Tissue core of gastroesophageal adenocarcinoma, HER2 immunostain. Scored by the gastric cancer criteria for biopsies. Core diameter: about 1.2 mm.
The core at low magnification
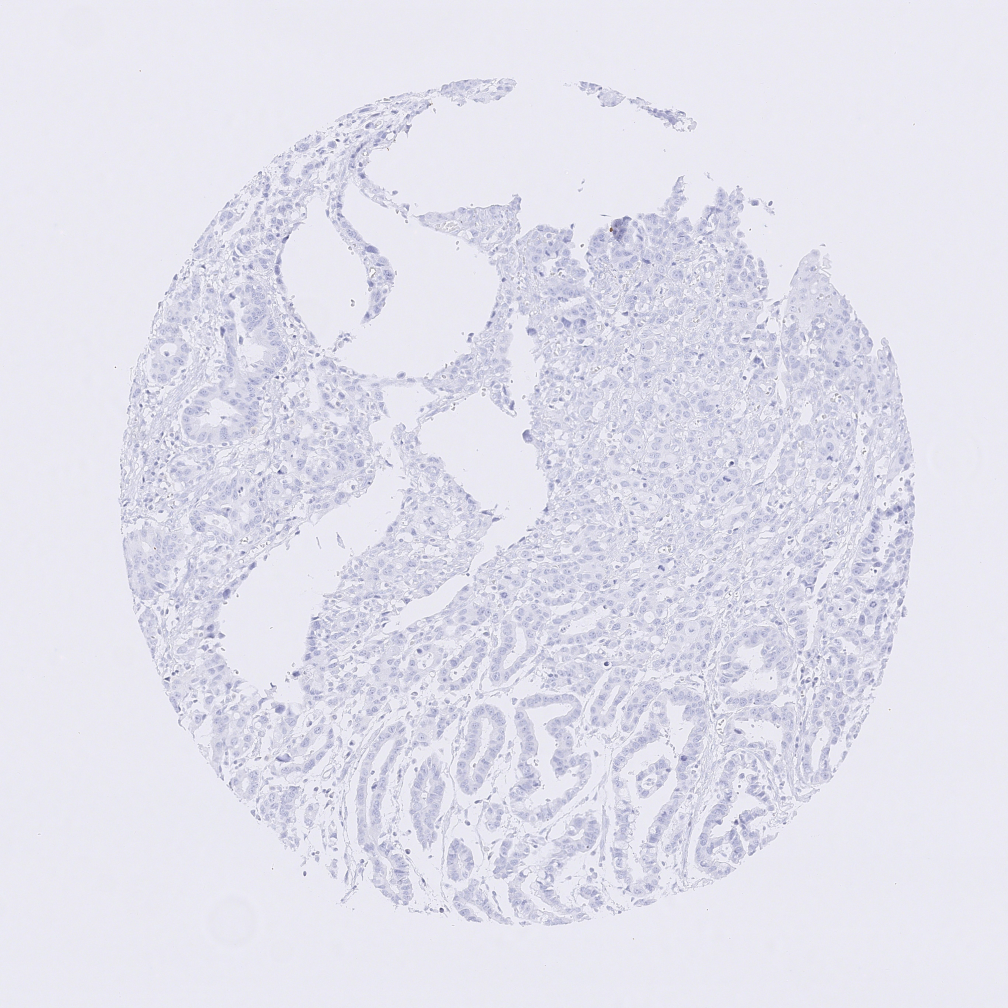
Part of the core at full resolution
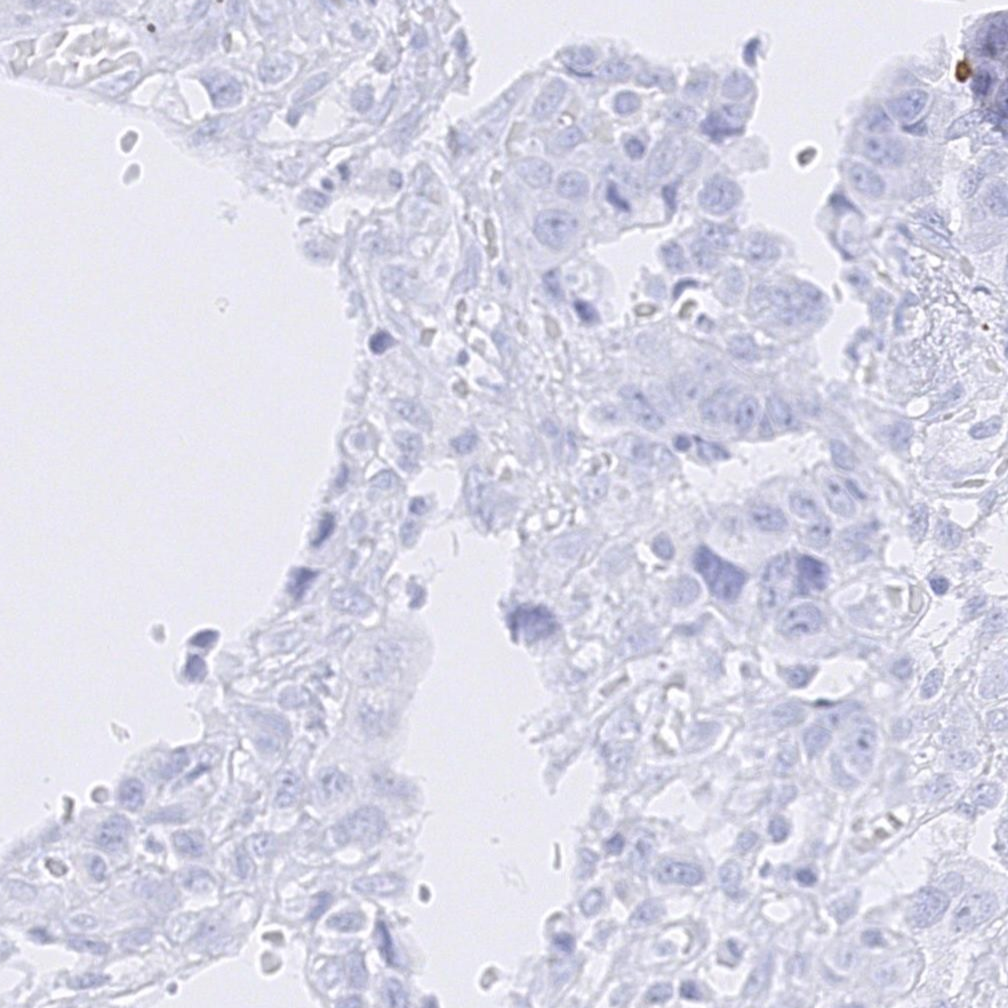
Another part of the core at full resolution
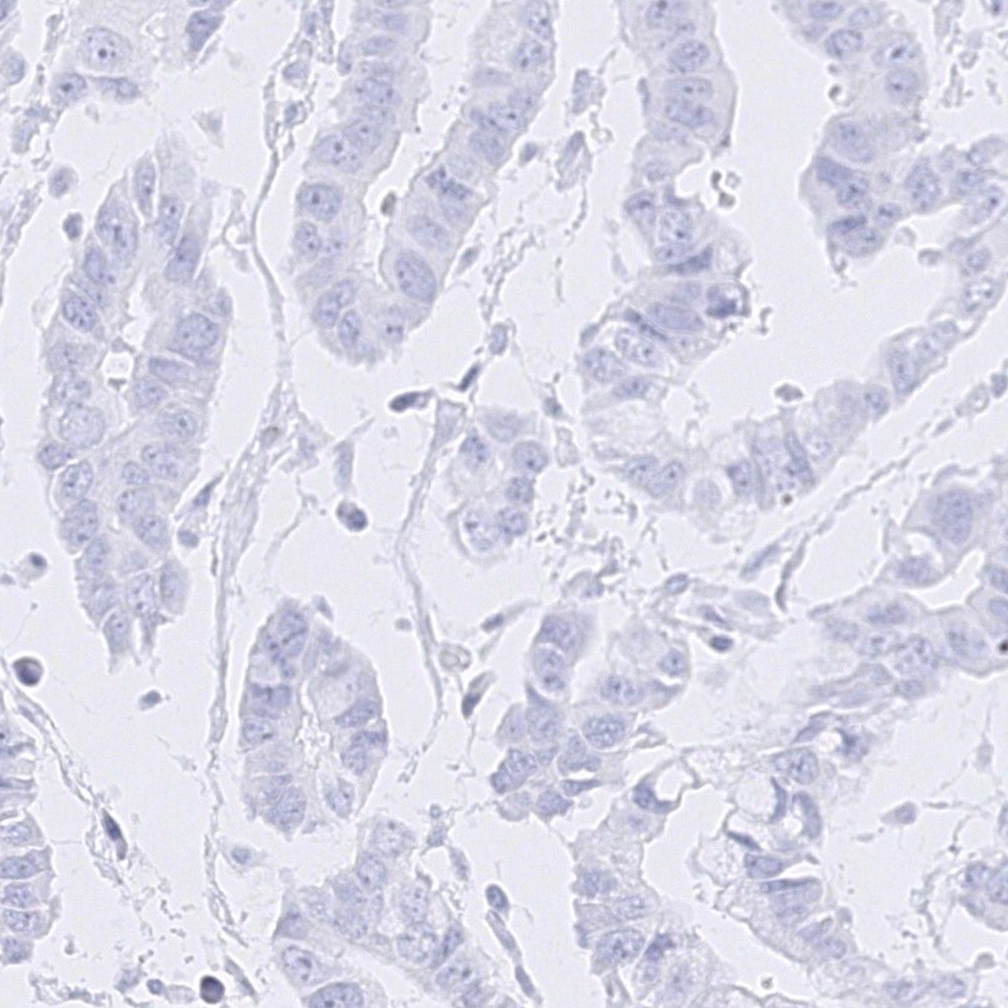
Negative for HER2 by immunohistochemistry (score 0).